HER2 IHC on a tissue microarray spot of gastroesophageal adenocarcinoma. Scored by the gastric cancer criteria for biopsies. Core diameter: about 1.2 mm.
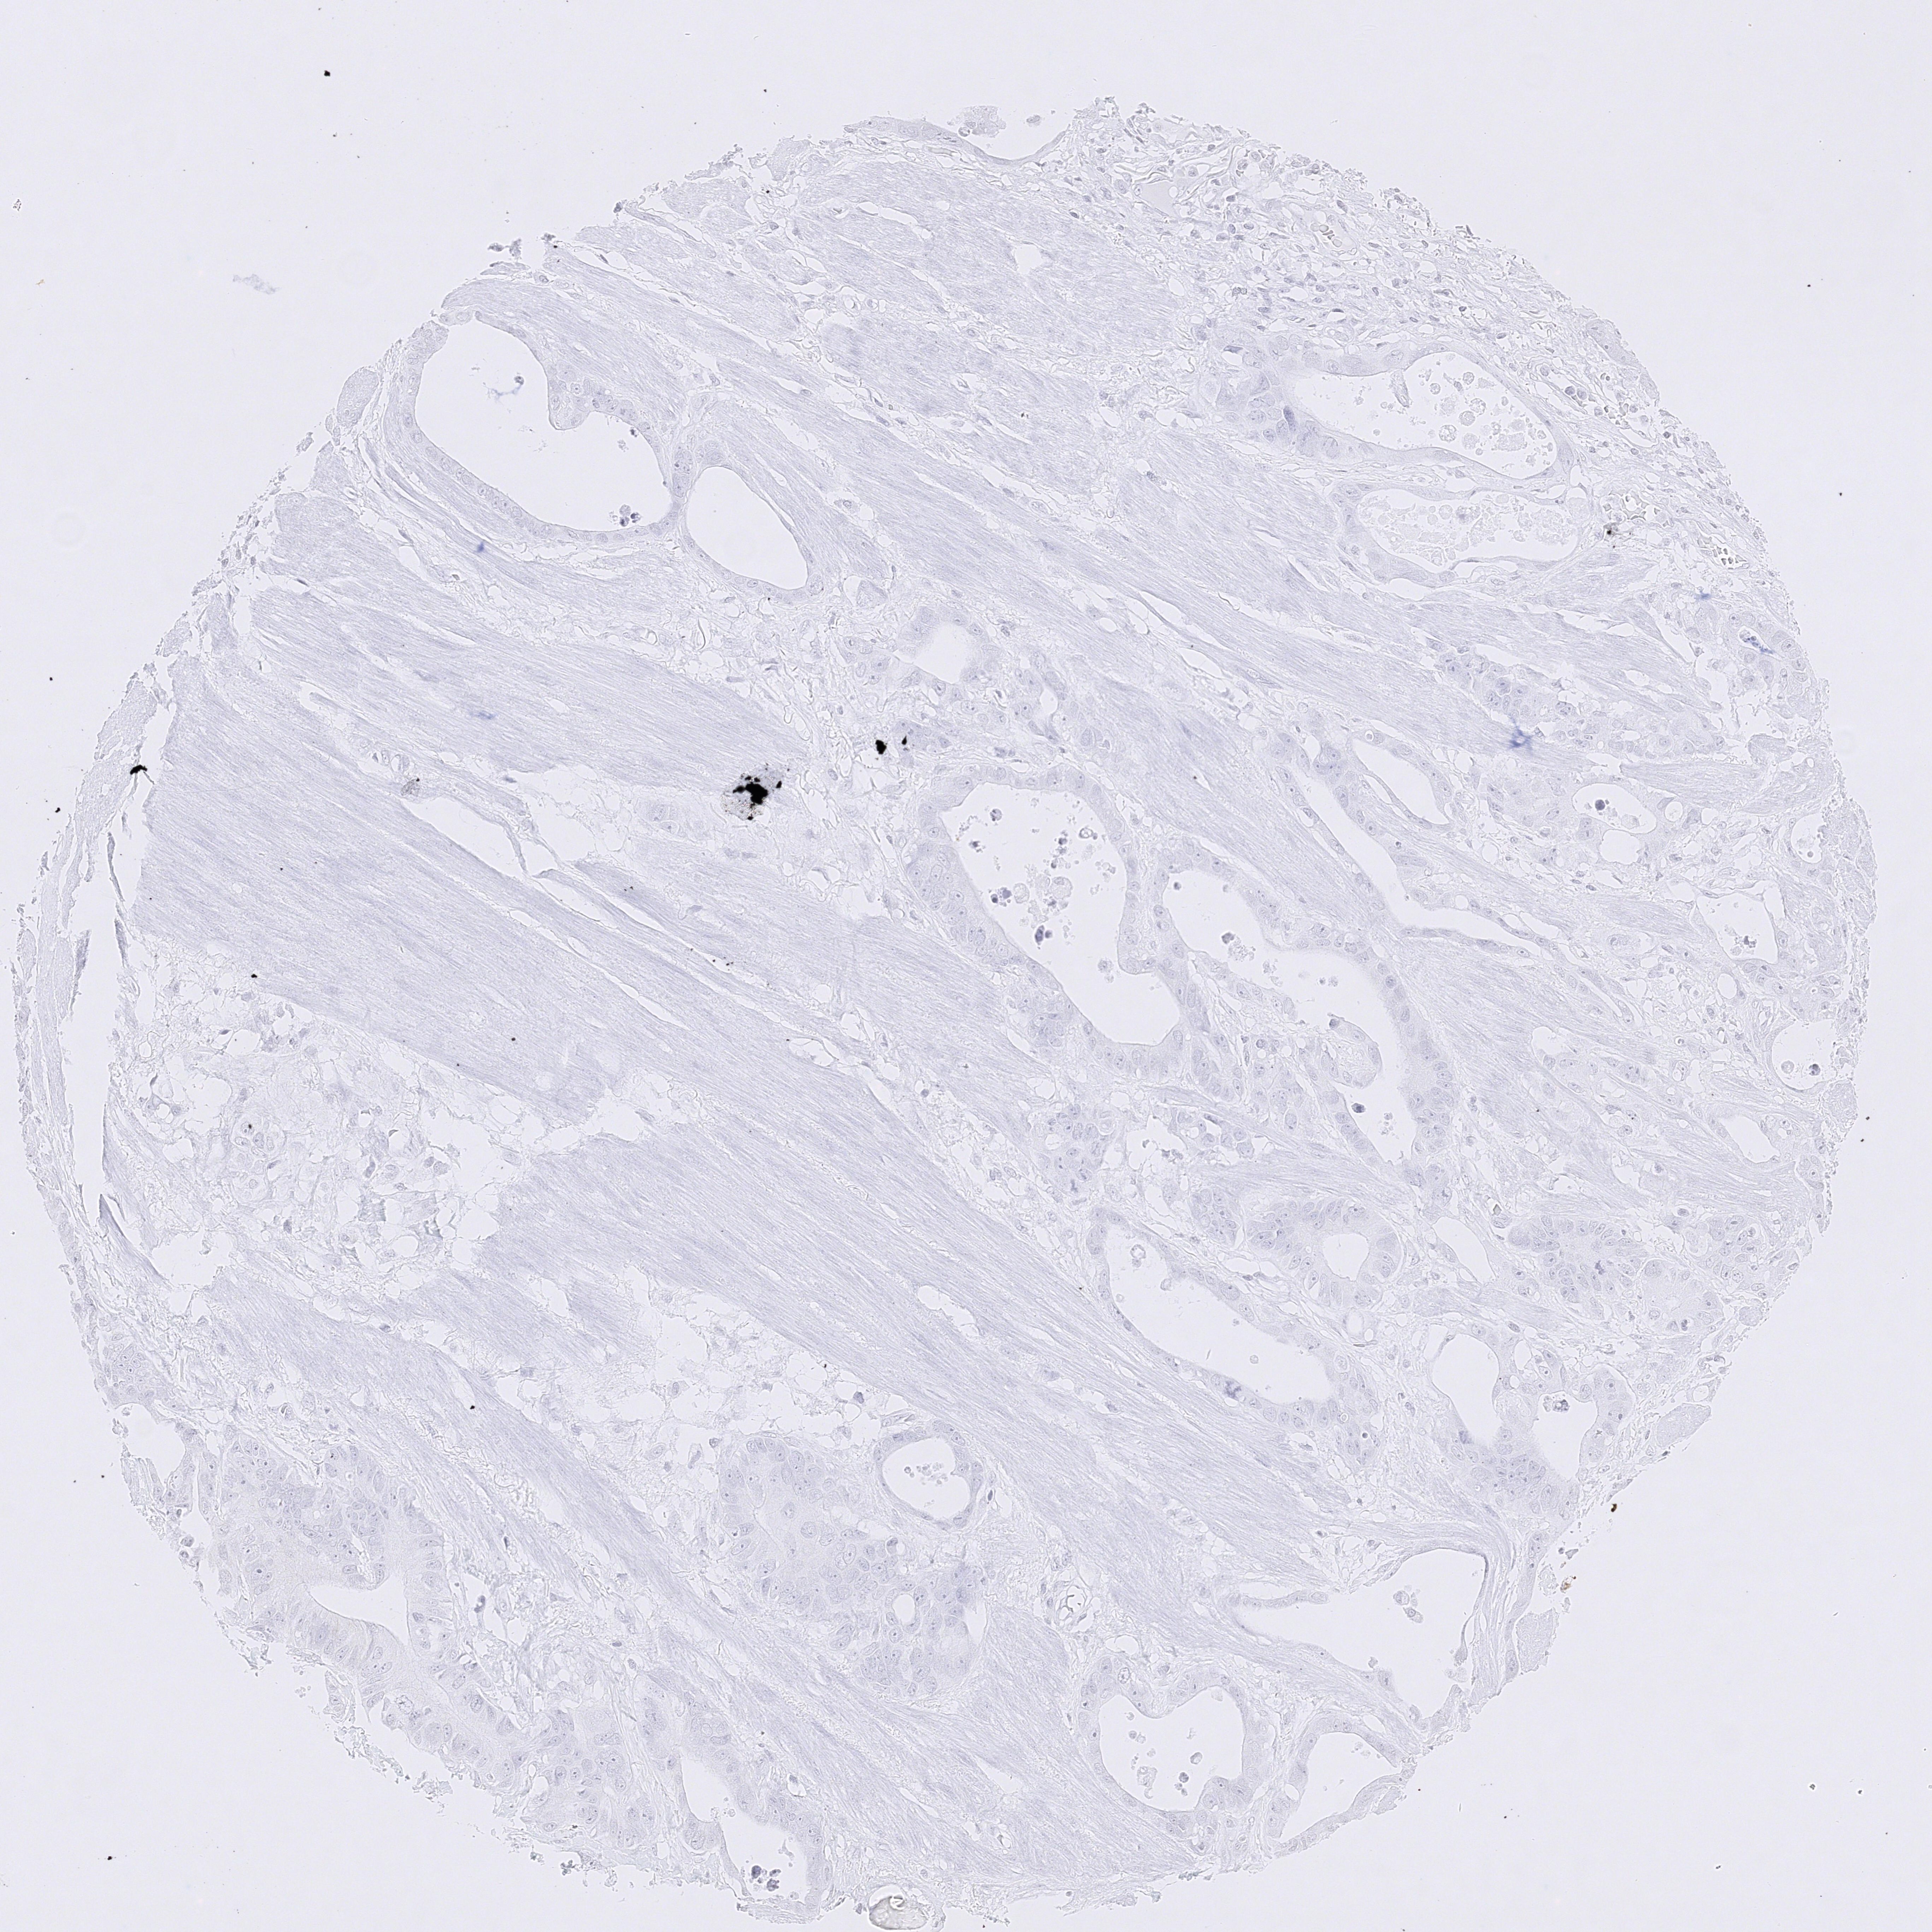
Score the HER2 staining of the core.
HER2 IHC score: 0, negative. This score means no membrane staining, or staining in fewer than 5 tumor cells.